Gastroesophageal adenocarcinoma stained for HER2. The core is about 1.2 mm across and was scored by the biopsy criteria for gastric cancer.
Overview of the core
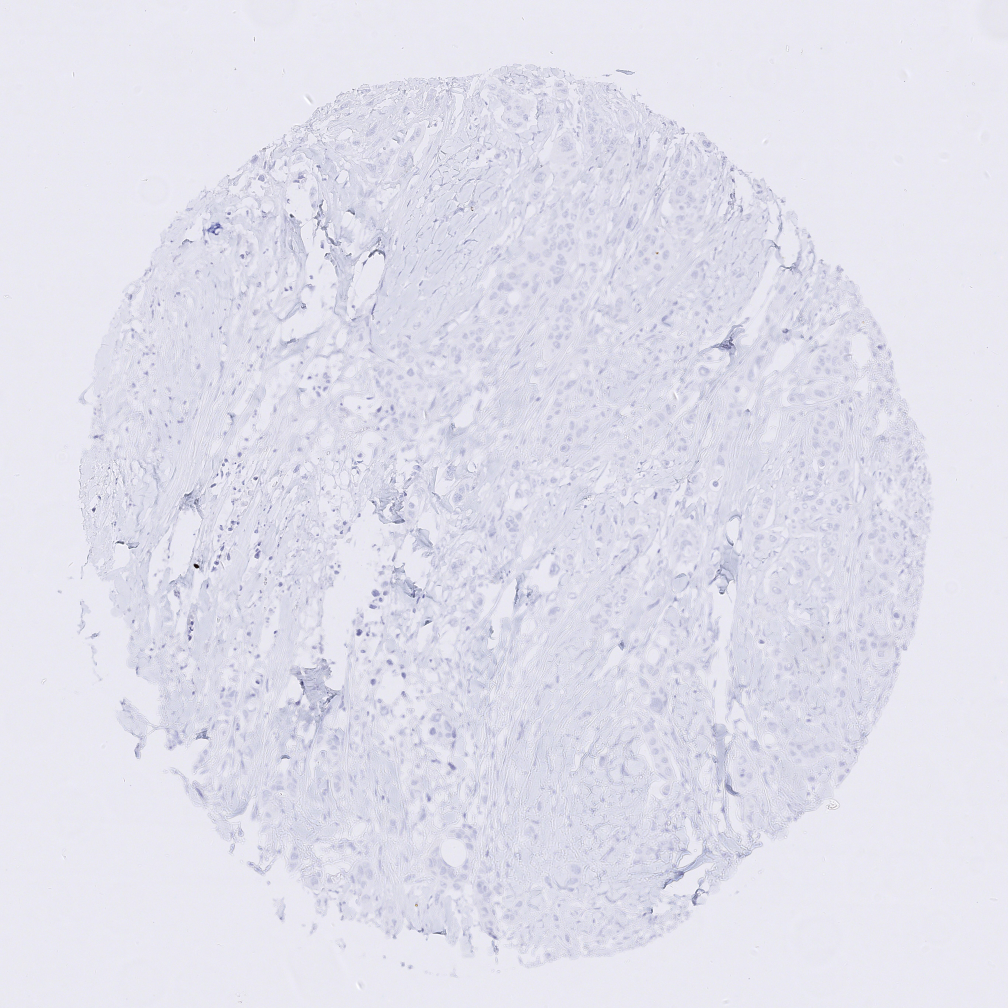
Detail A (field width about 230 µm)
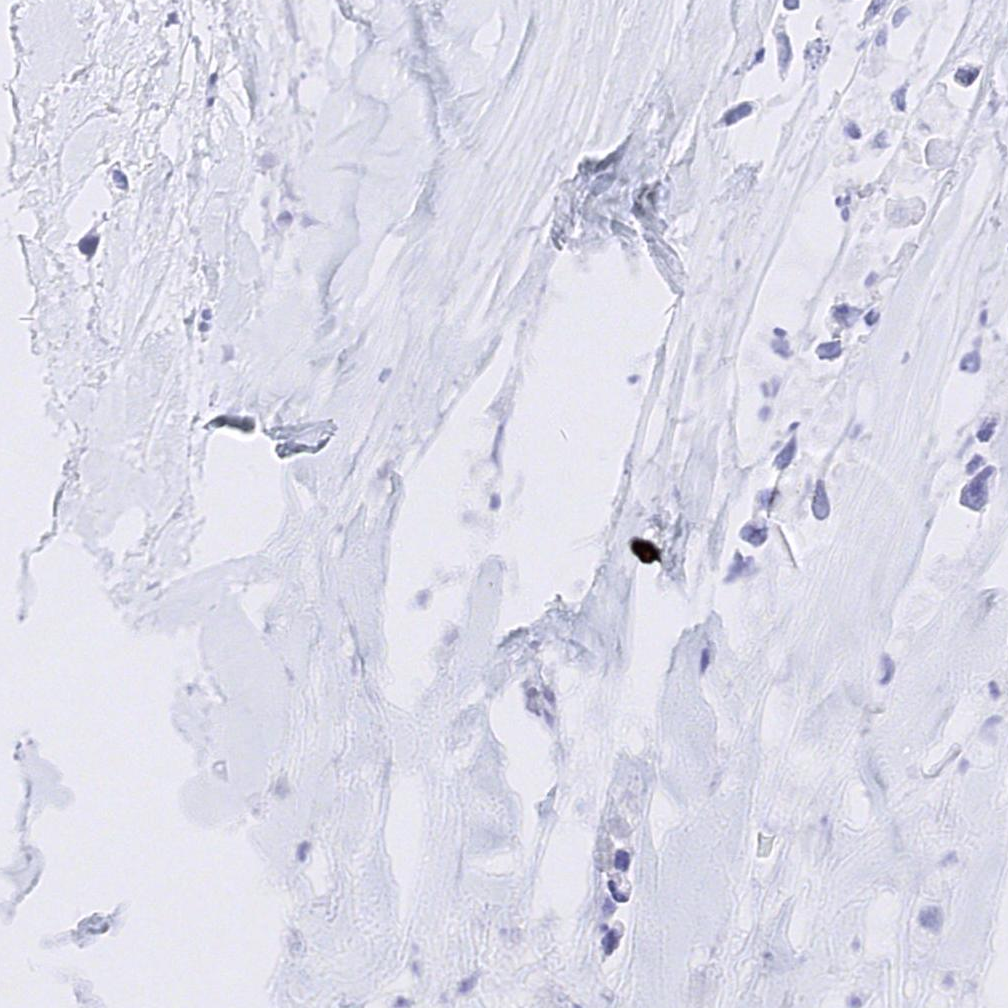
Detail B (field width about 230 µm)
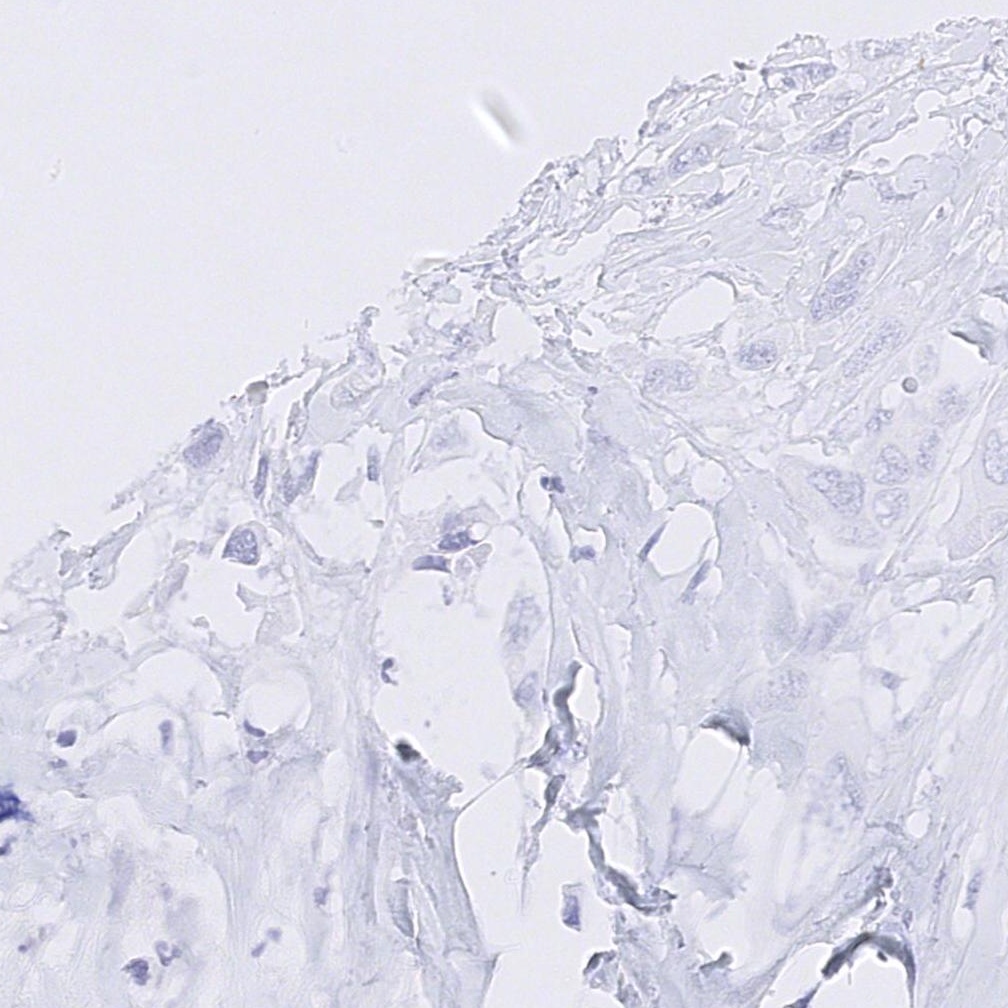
HER2 score 0, negative.